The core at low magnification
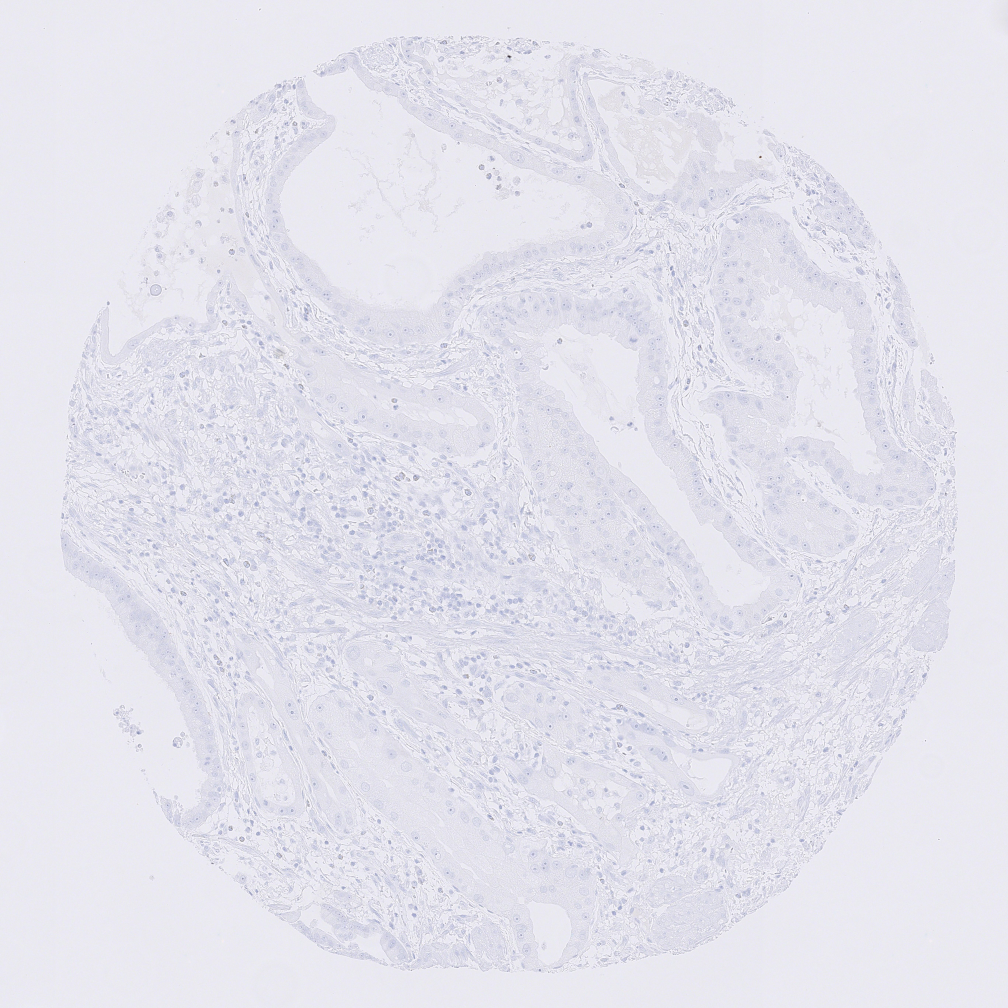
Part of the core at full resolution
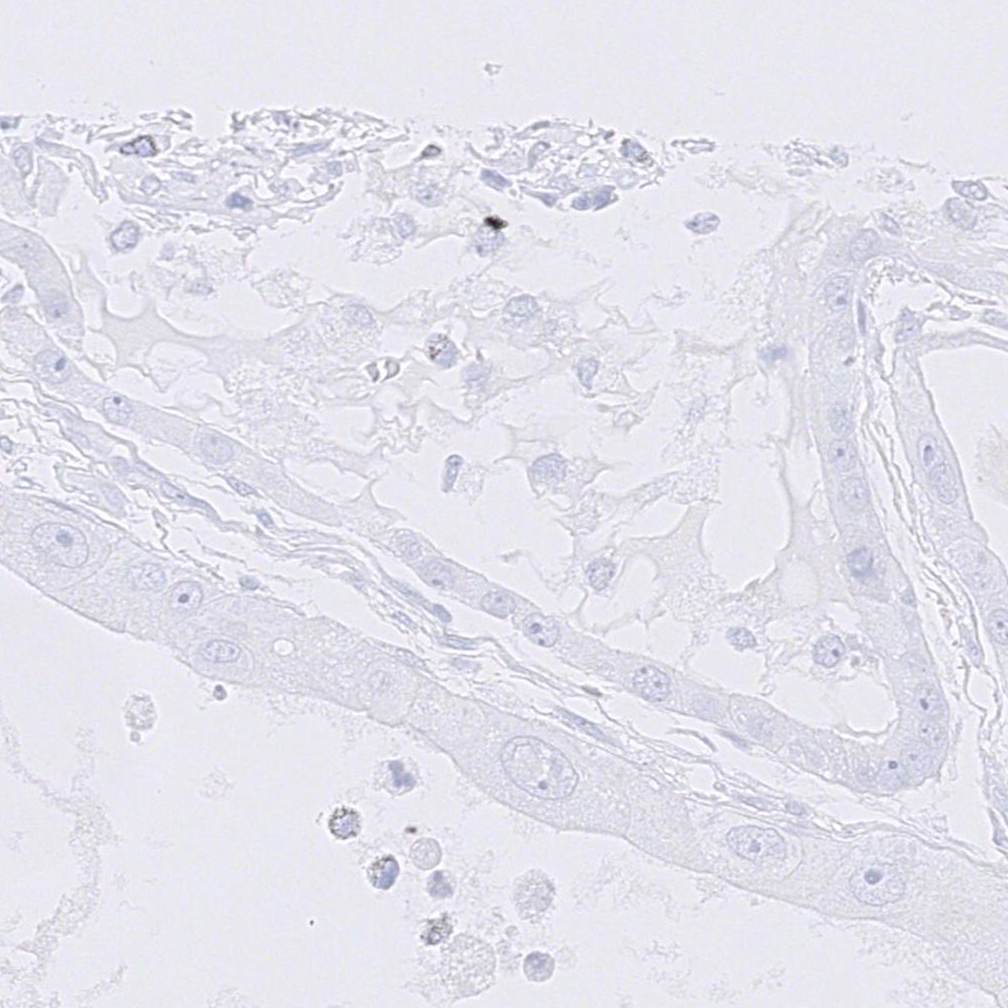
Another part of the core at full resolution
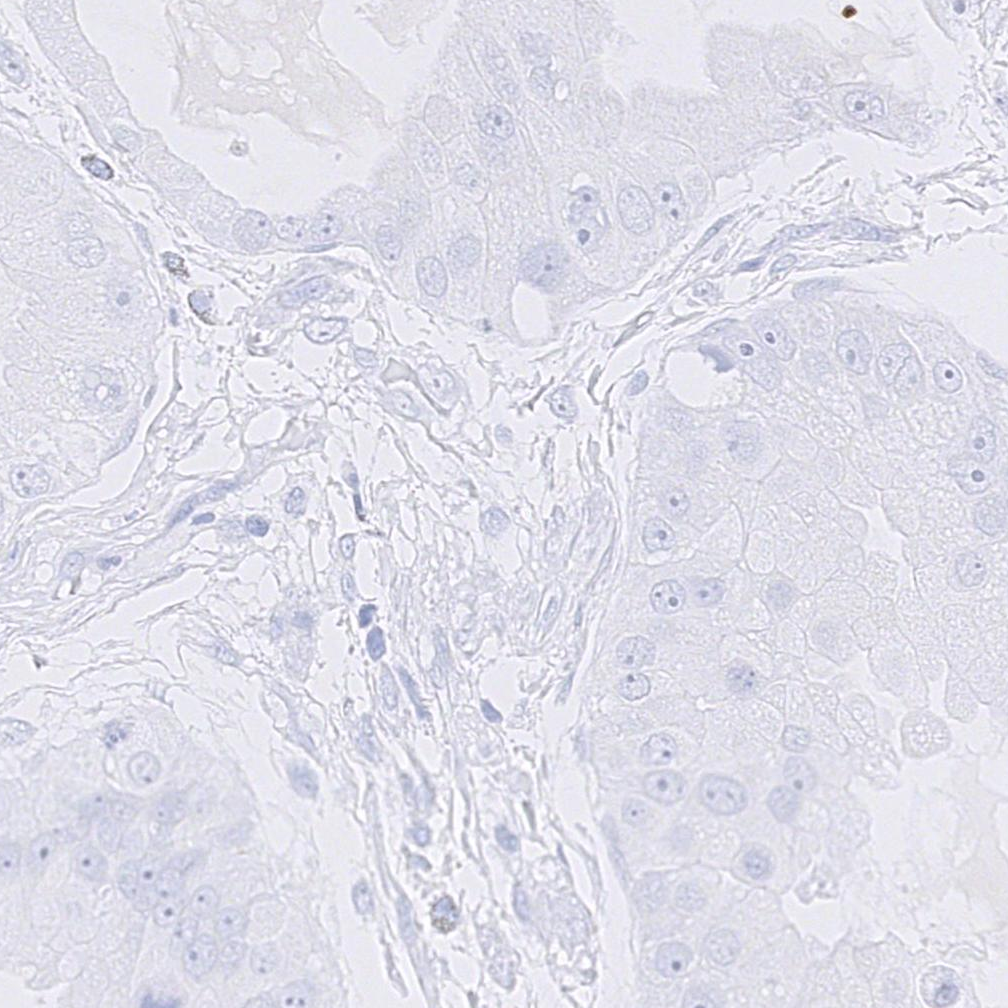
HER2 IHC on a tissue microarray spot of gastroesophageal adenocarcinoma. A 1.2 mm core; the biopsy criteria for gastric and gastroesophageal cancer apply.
HER2 score: 0
Interpretation: negative